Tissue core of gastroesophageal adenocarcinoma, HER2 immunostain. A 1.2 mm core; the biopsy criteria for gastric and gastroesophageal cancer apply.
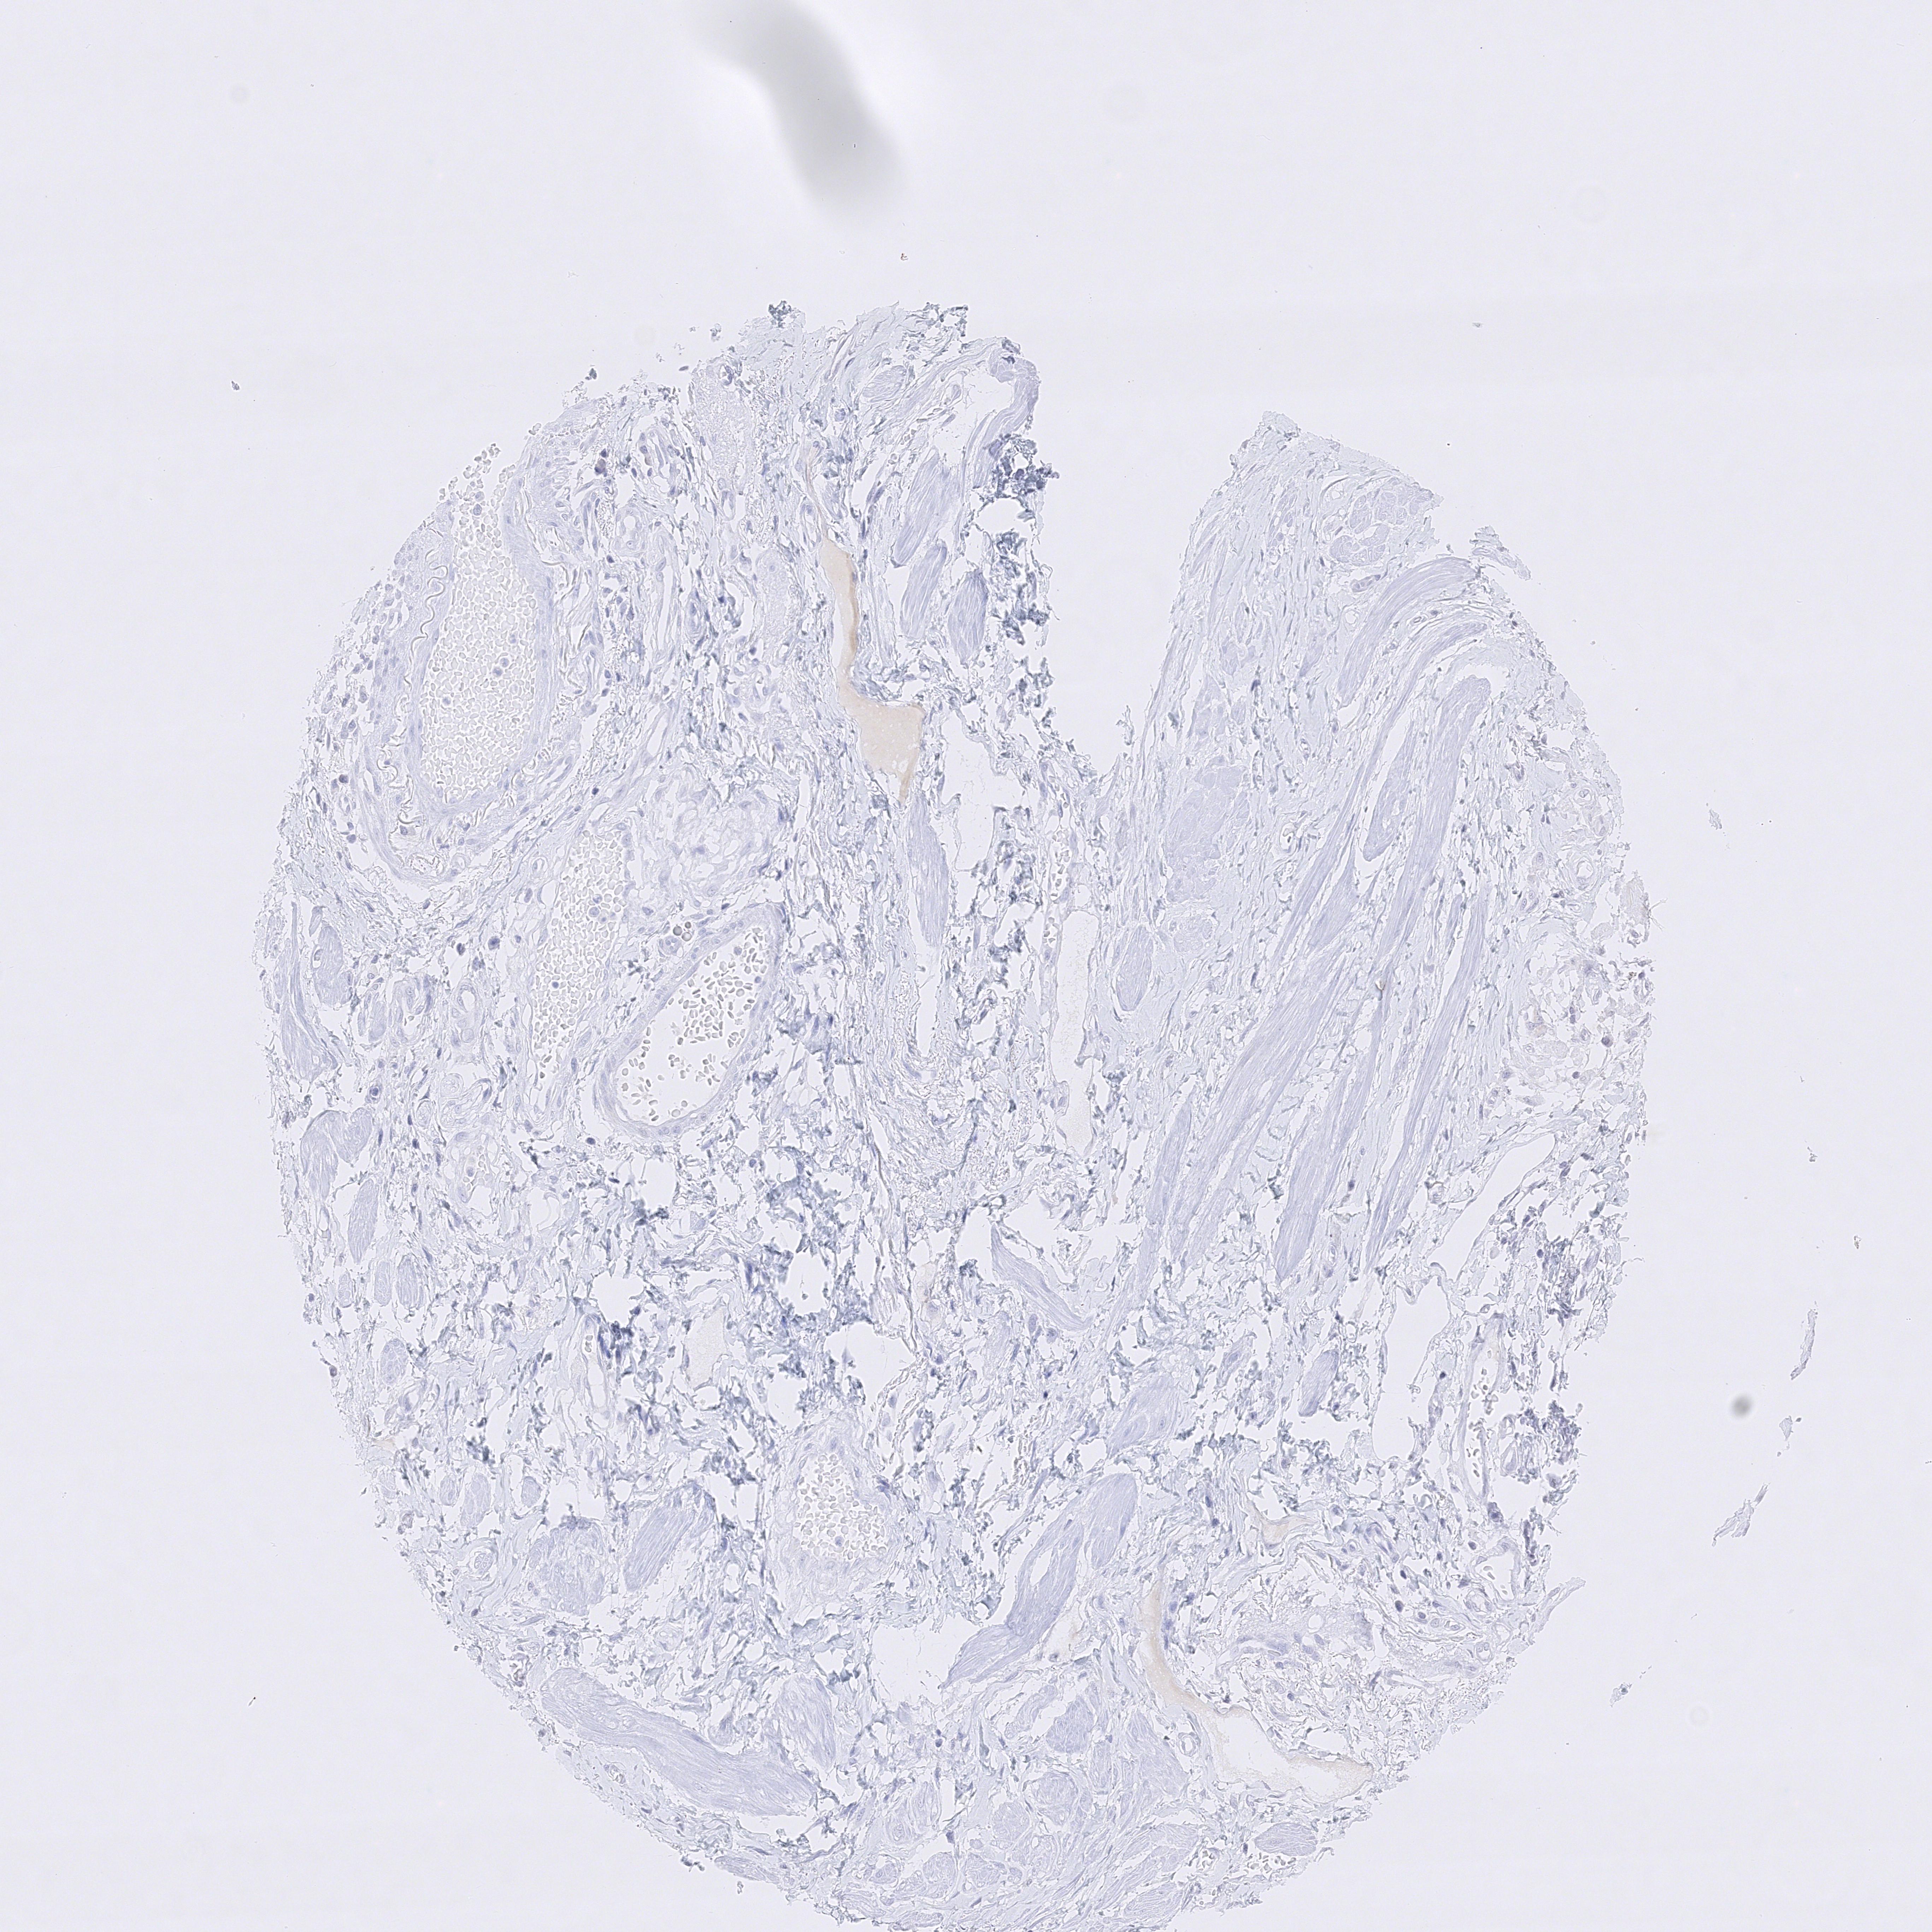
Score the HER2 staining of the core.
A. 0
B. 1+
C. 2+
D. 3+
A. 0